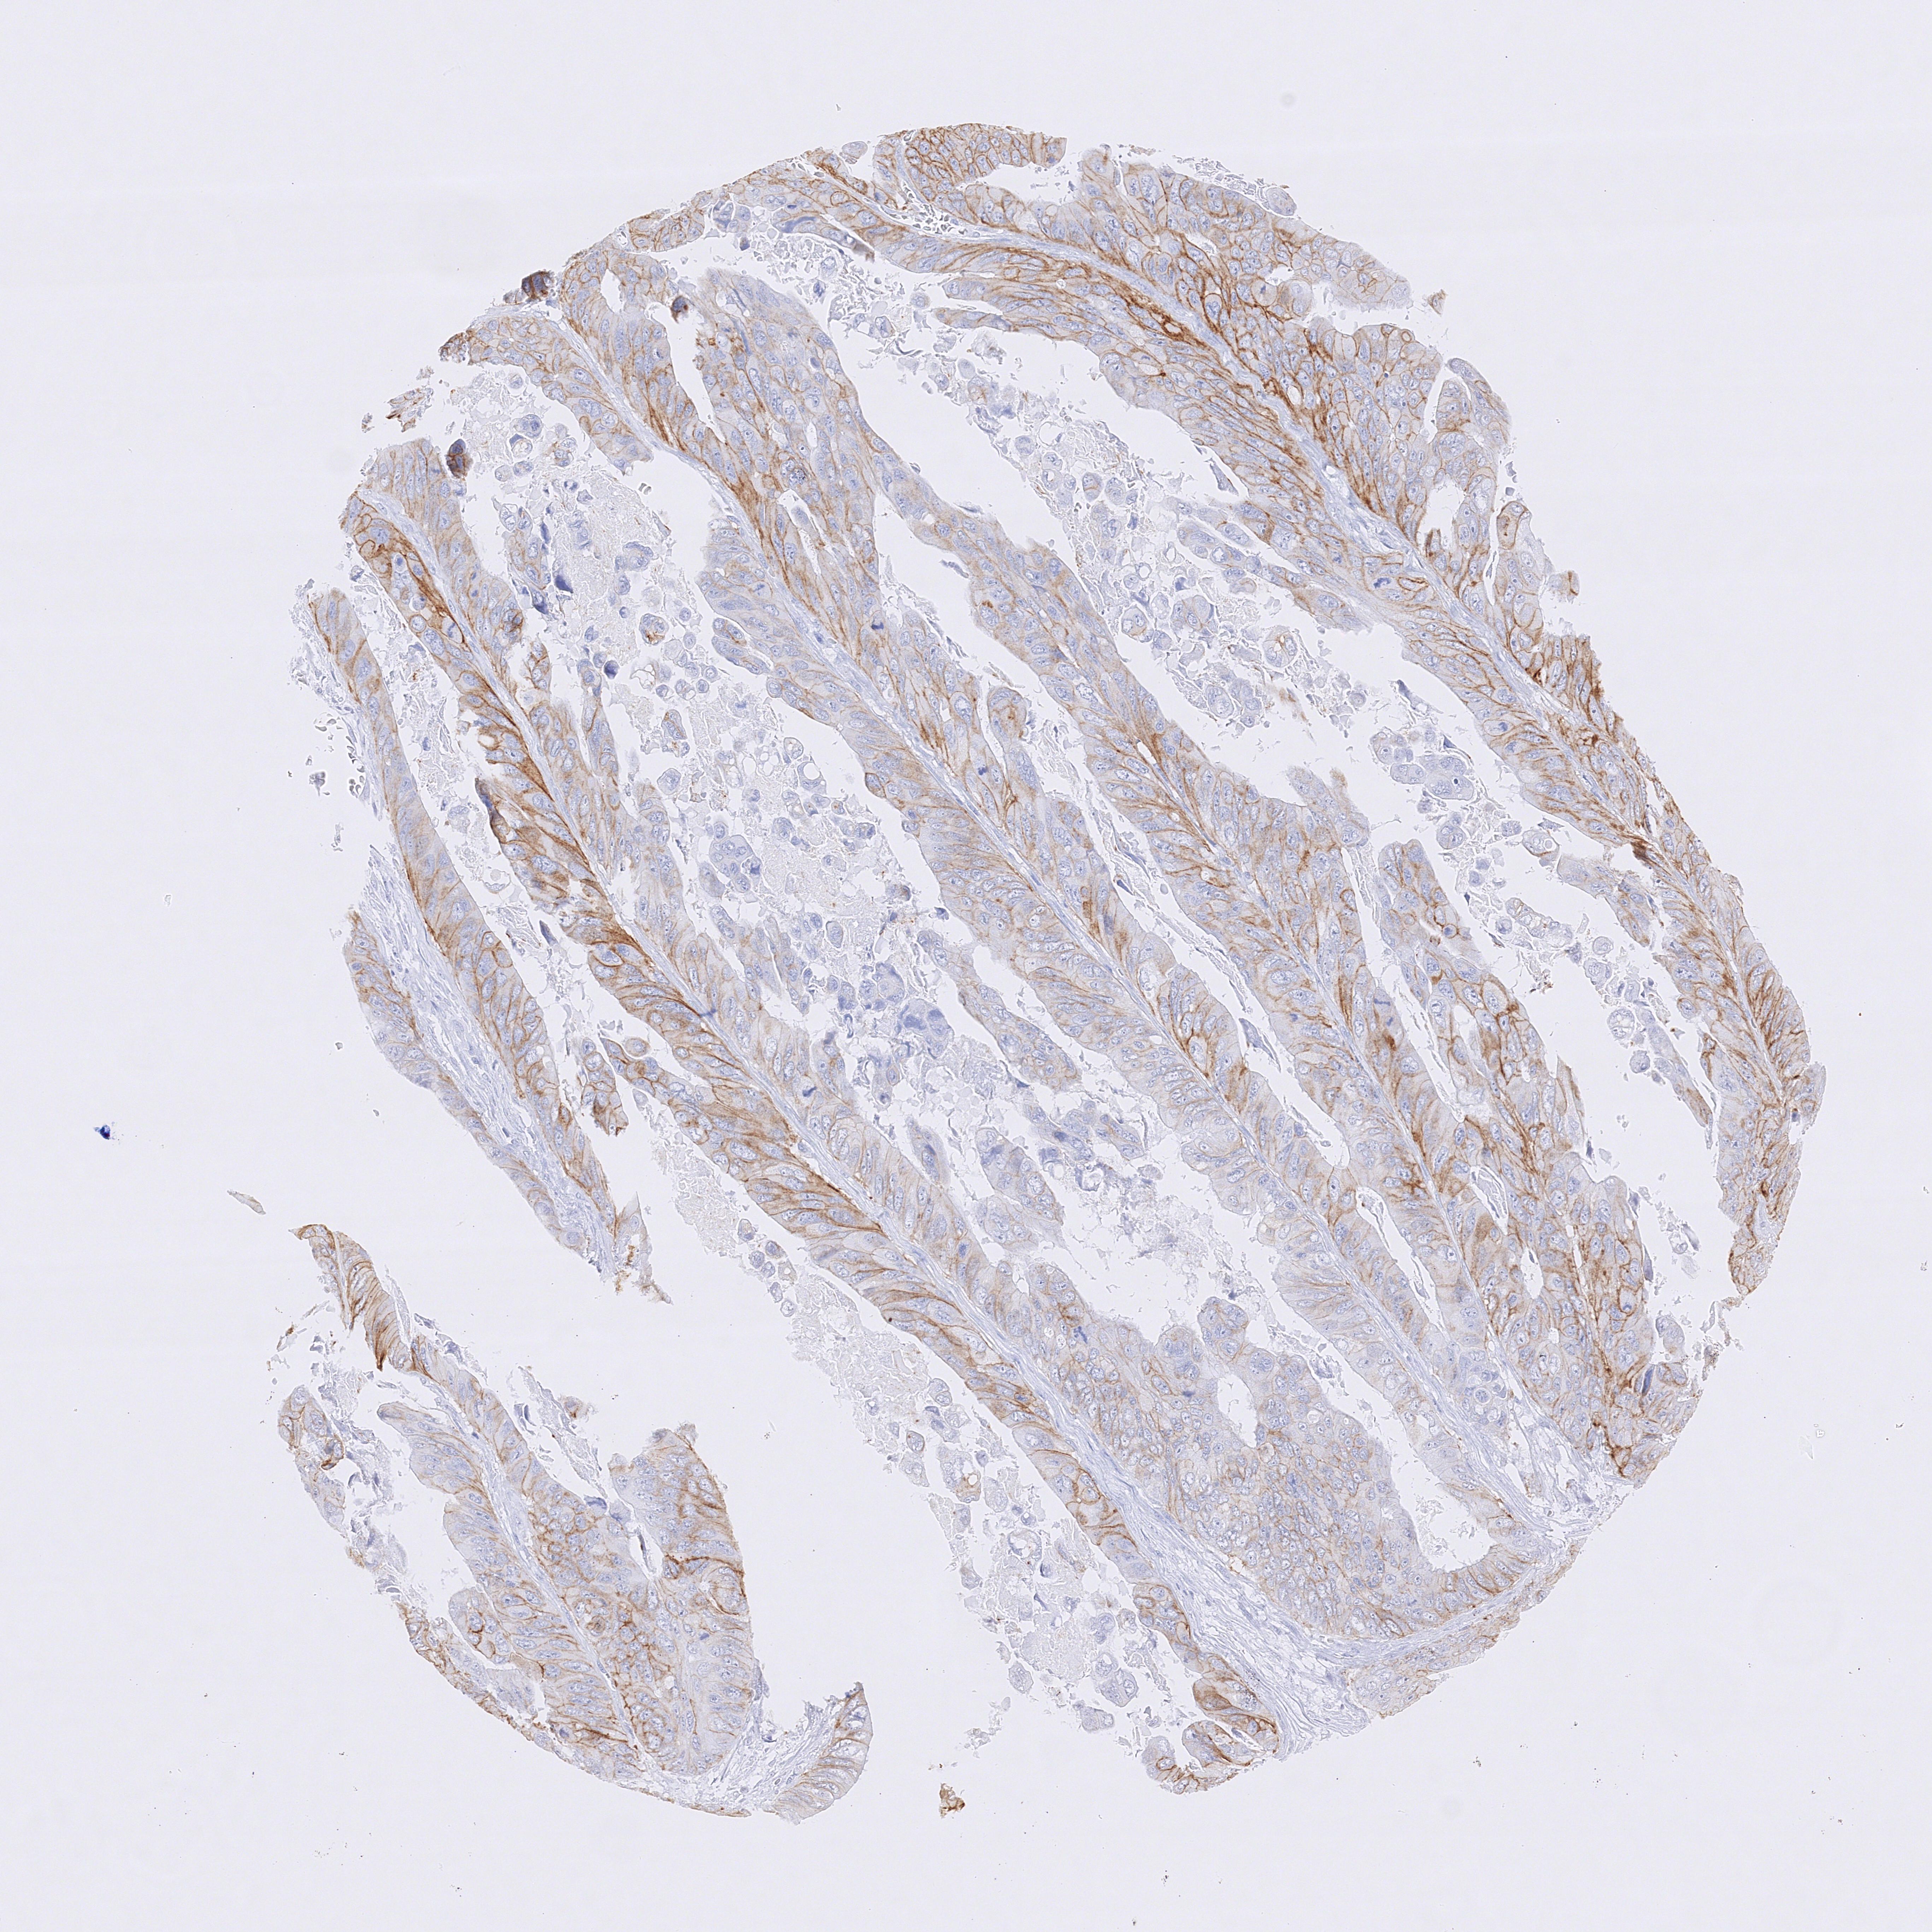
Tissue core of gastroesophageal adenocarcinoma, HER2 immunostain.
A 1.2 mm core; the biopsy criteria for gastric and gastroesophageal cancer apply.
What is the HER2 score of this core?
Score 2+, which is equivocal.
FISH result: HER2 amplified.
IHC 2+ with this result gives a final HER2 status of positive.